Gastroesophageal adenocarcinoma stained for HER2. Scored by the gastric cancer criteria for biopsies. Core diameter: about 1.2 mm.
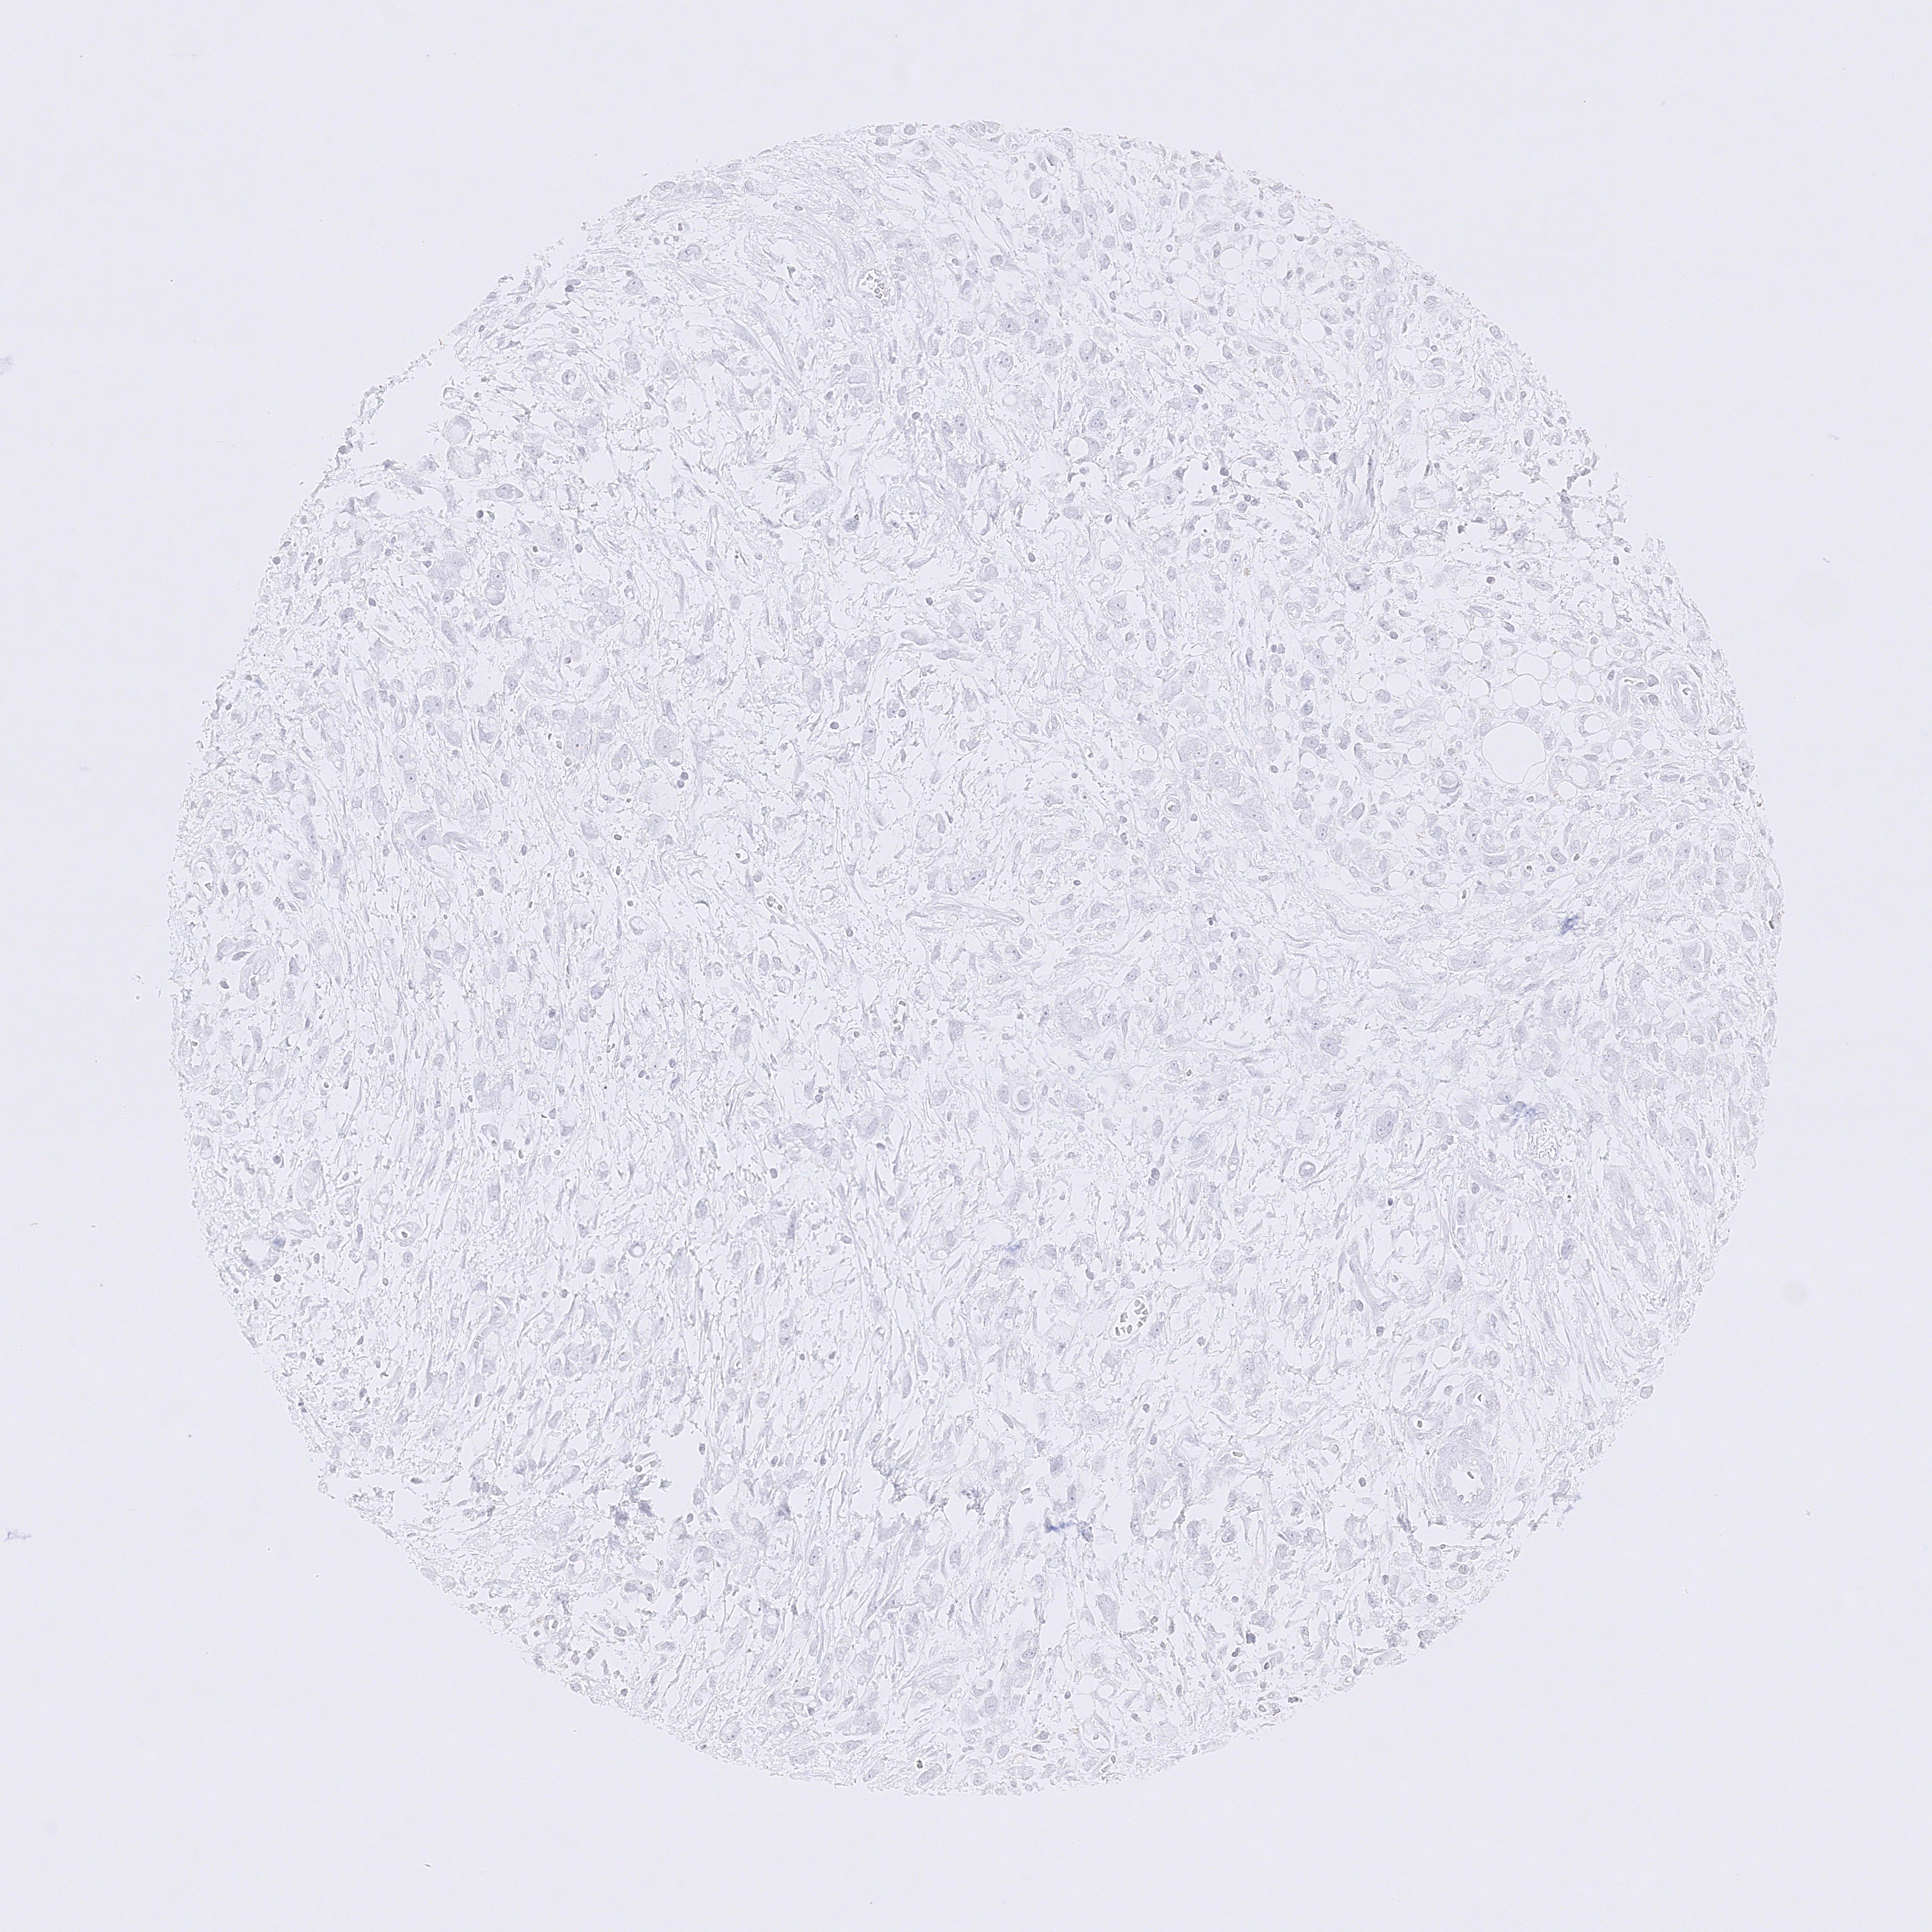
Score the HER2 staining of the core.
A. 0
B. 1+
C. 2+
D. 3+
A. 0